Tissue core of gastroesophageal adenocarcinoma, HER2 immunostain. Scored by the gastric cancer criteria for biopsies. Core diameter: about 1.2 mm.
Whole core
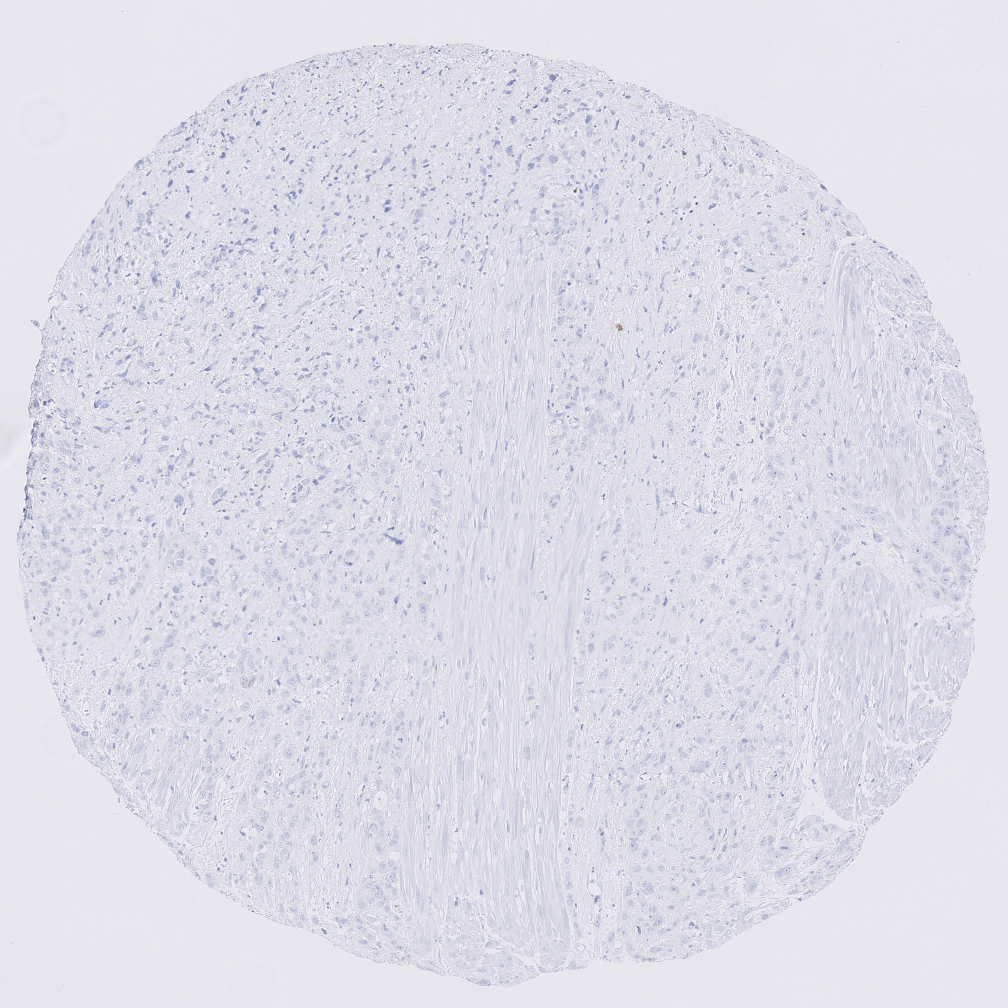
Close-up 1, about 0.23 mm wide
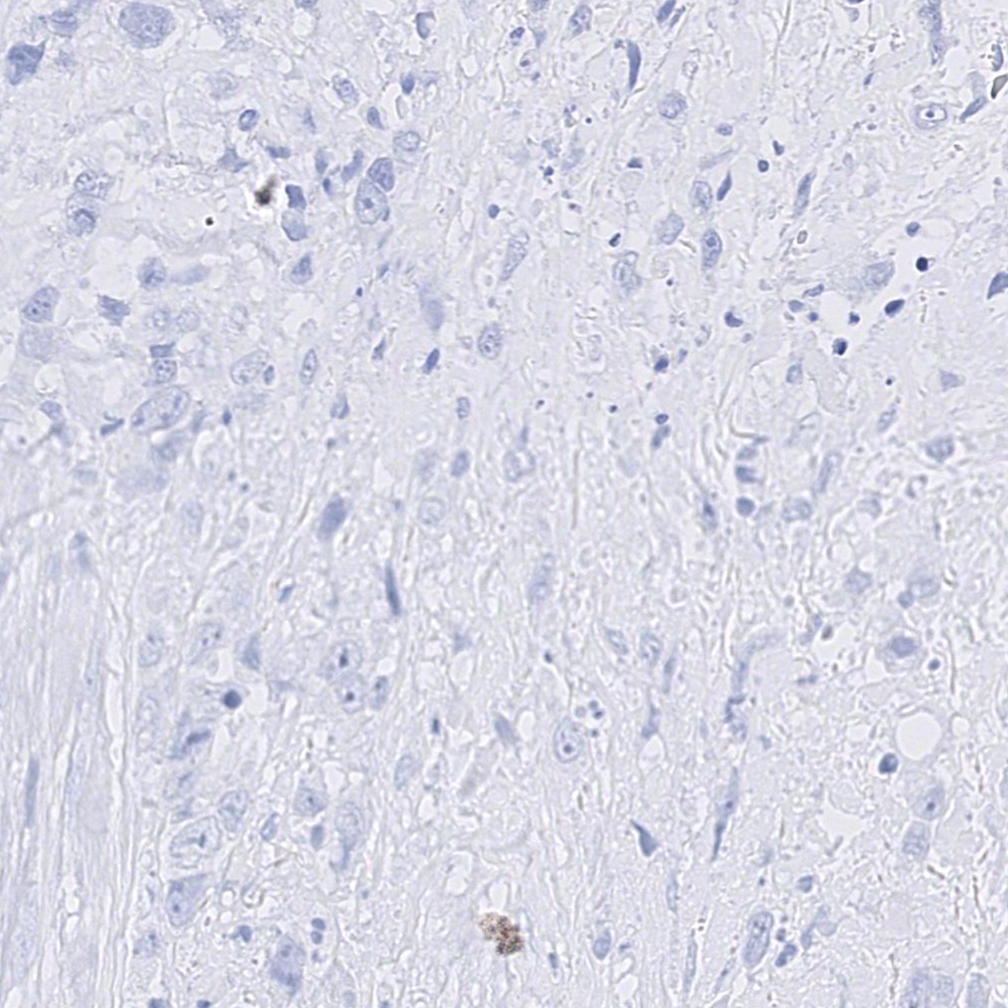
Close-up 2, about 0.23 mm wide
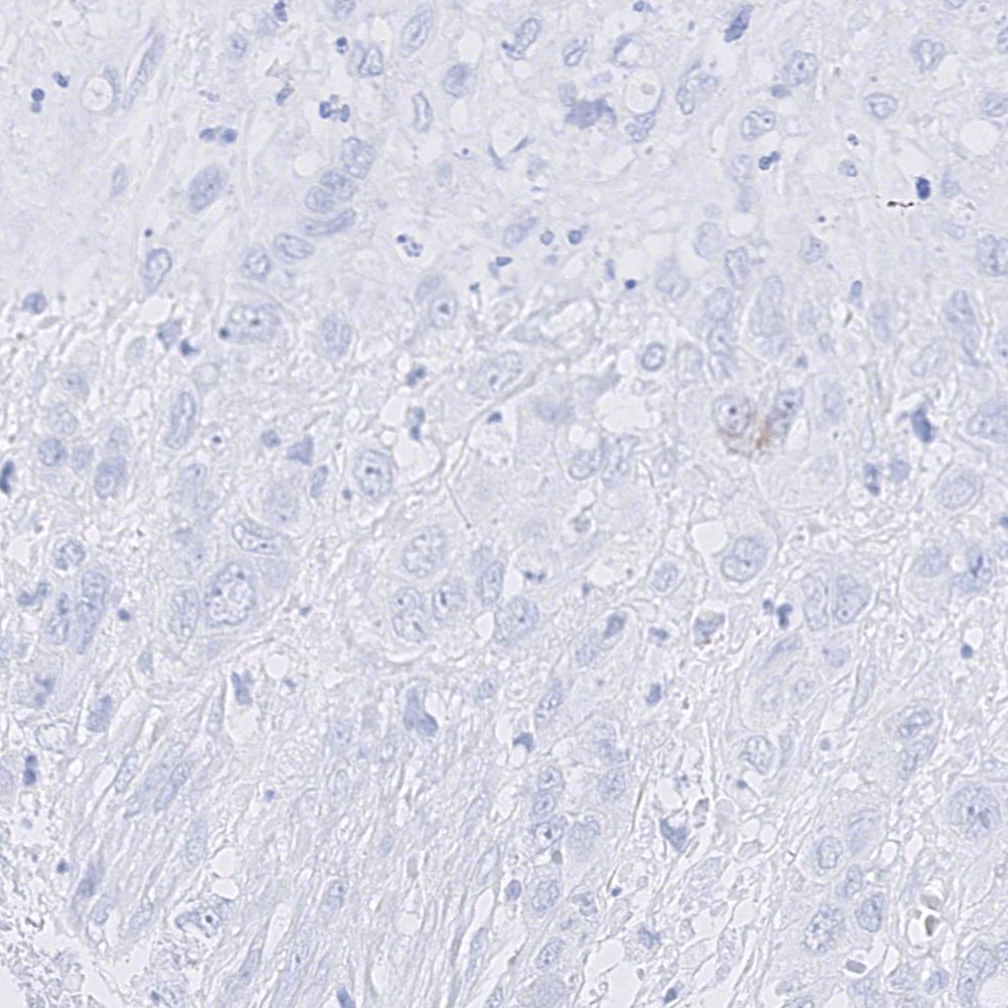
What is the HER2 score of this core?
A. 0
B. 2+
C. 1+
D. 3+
A. 0